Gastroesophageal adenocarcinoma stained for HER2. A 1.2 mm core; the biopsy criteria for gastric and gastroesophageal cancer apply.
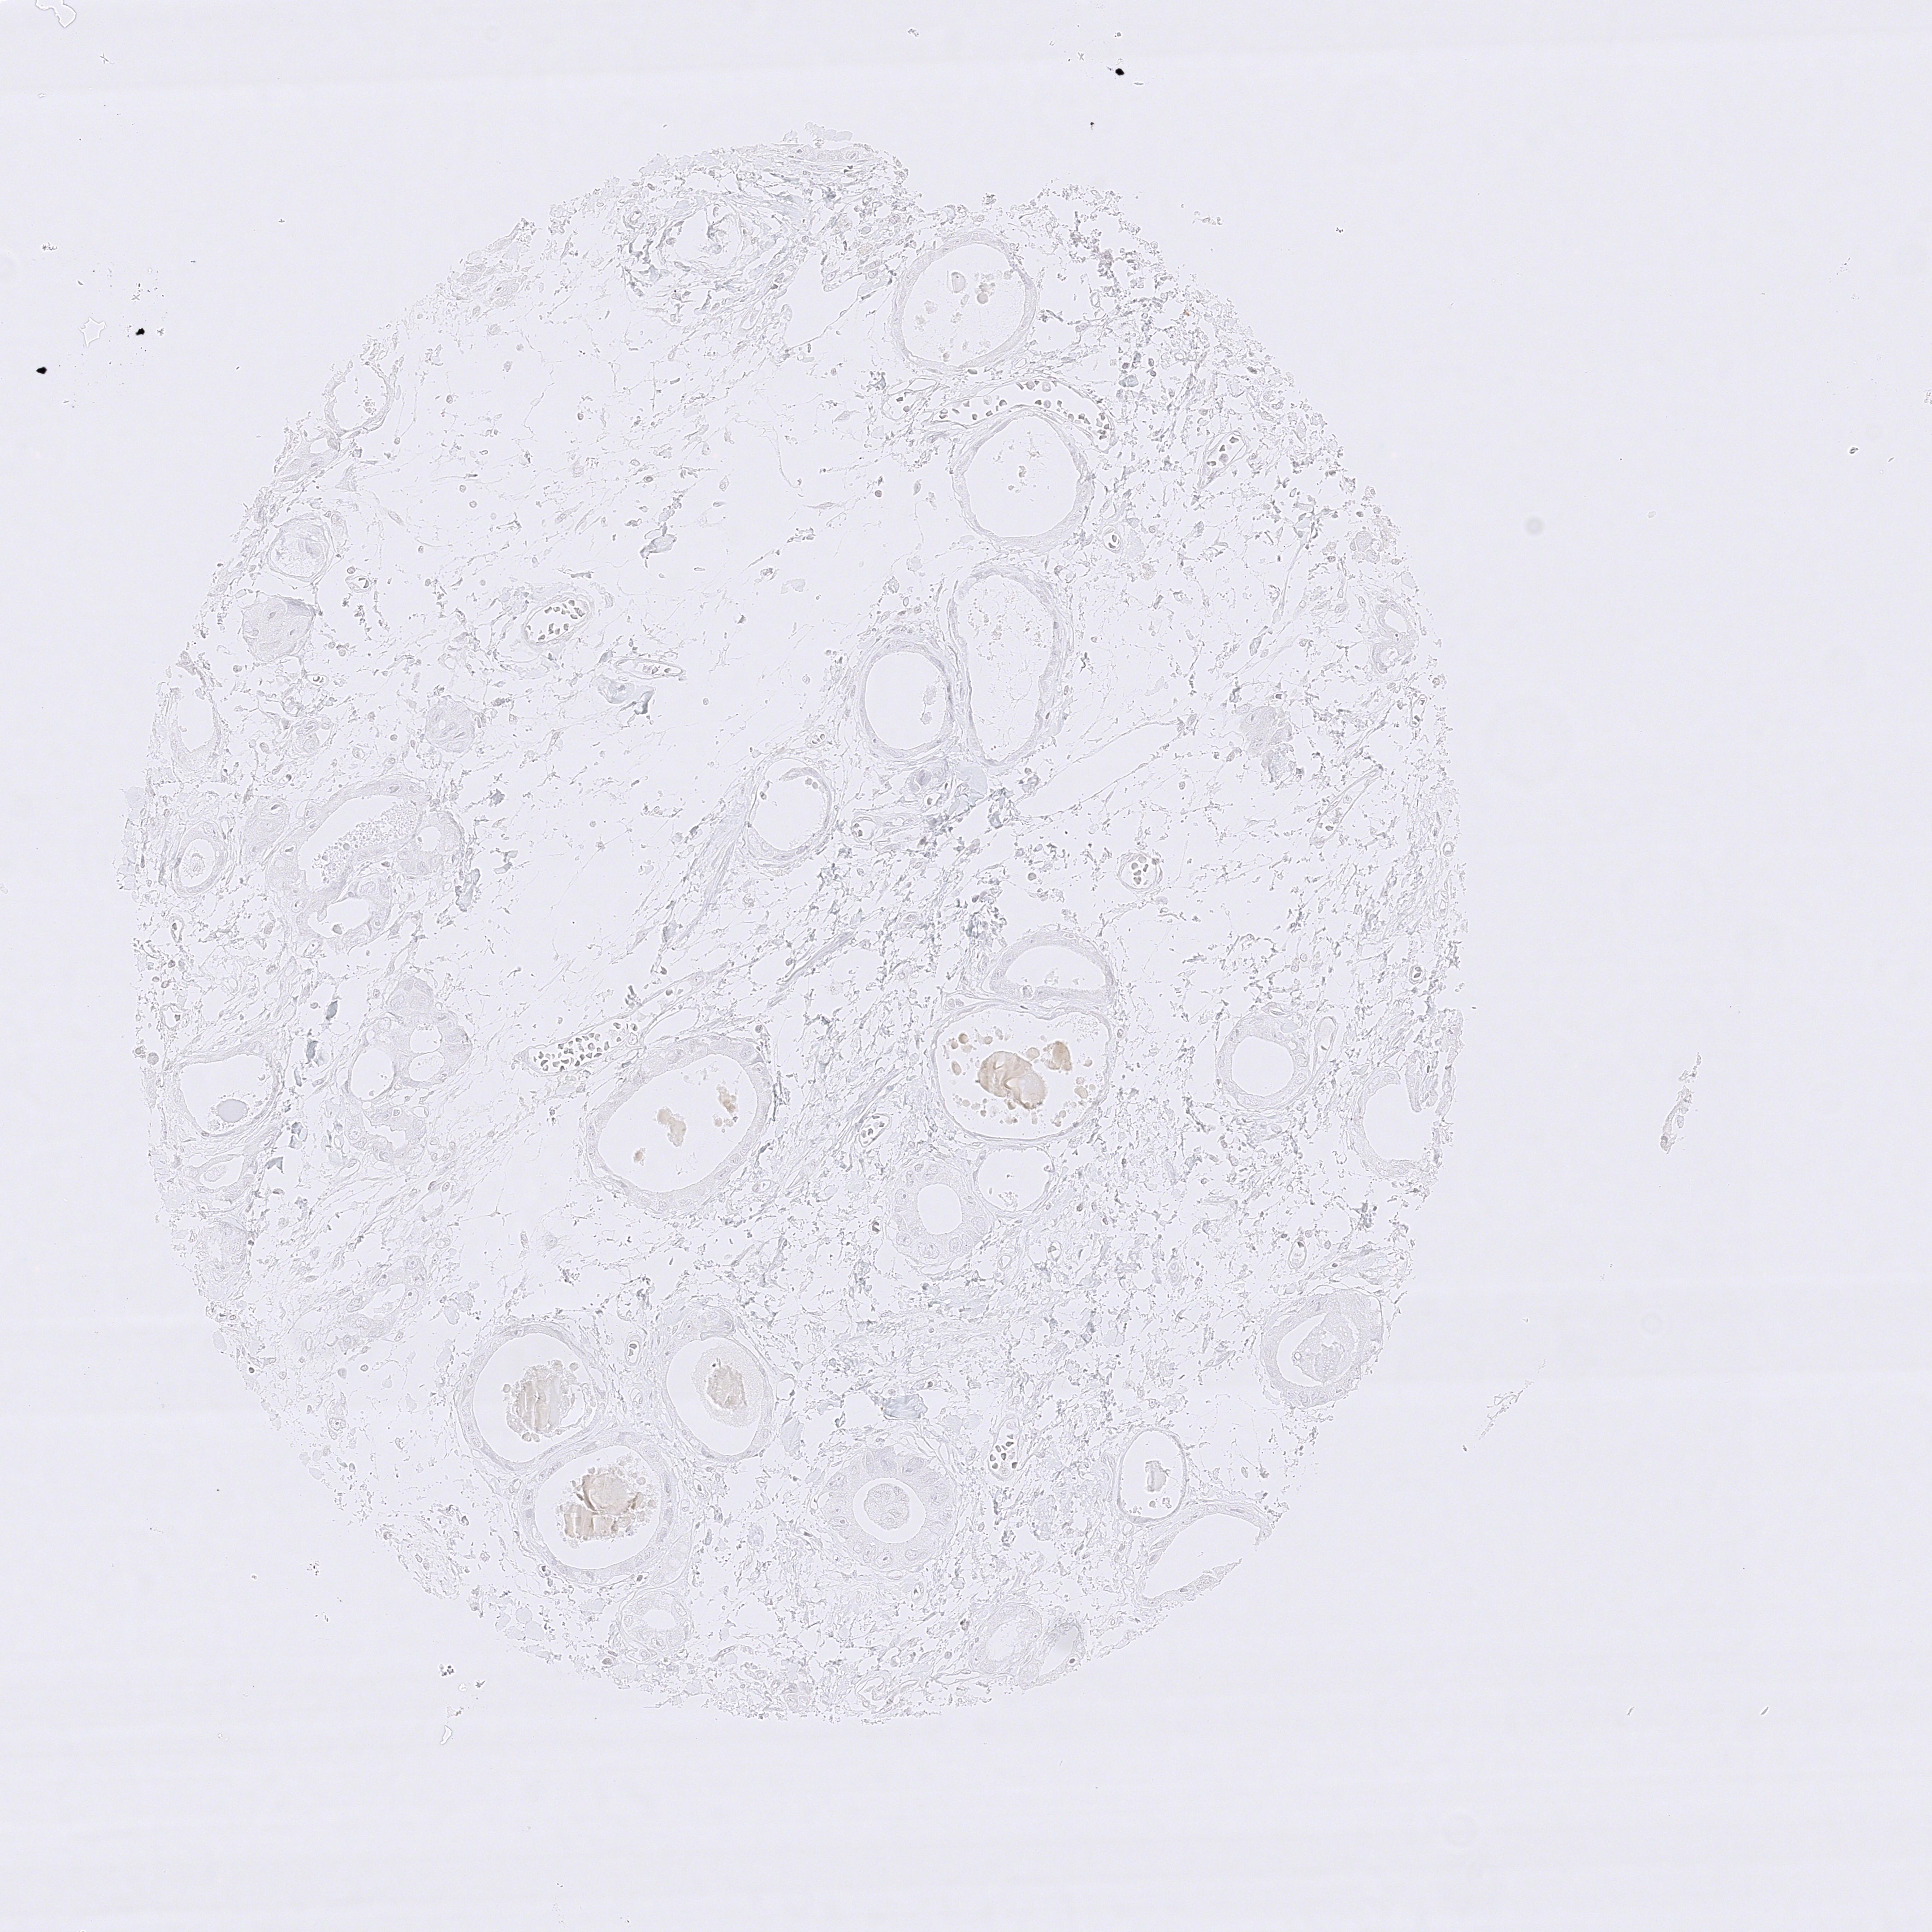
Negative for HER2 by immunohistochemistry (score 0).